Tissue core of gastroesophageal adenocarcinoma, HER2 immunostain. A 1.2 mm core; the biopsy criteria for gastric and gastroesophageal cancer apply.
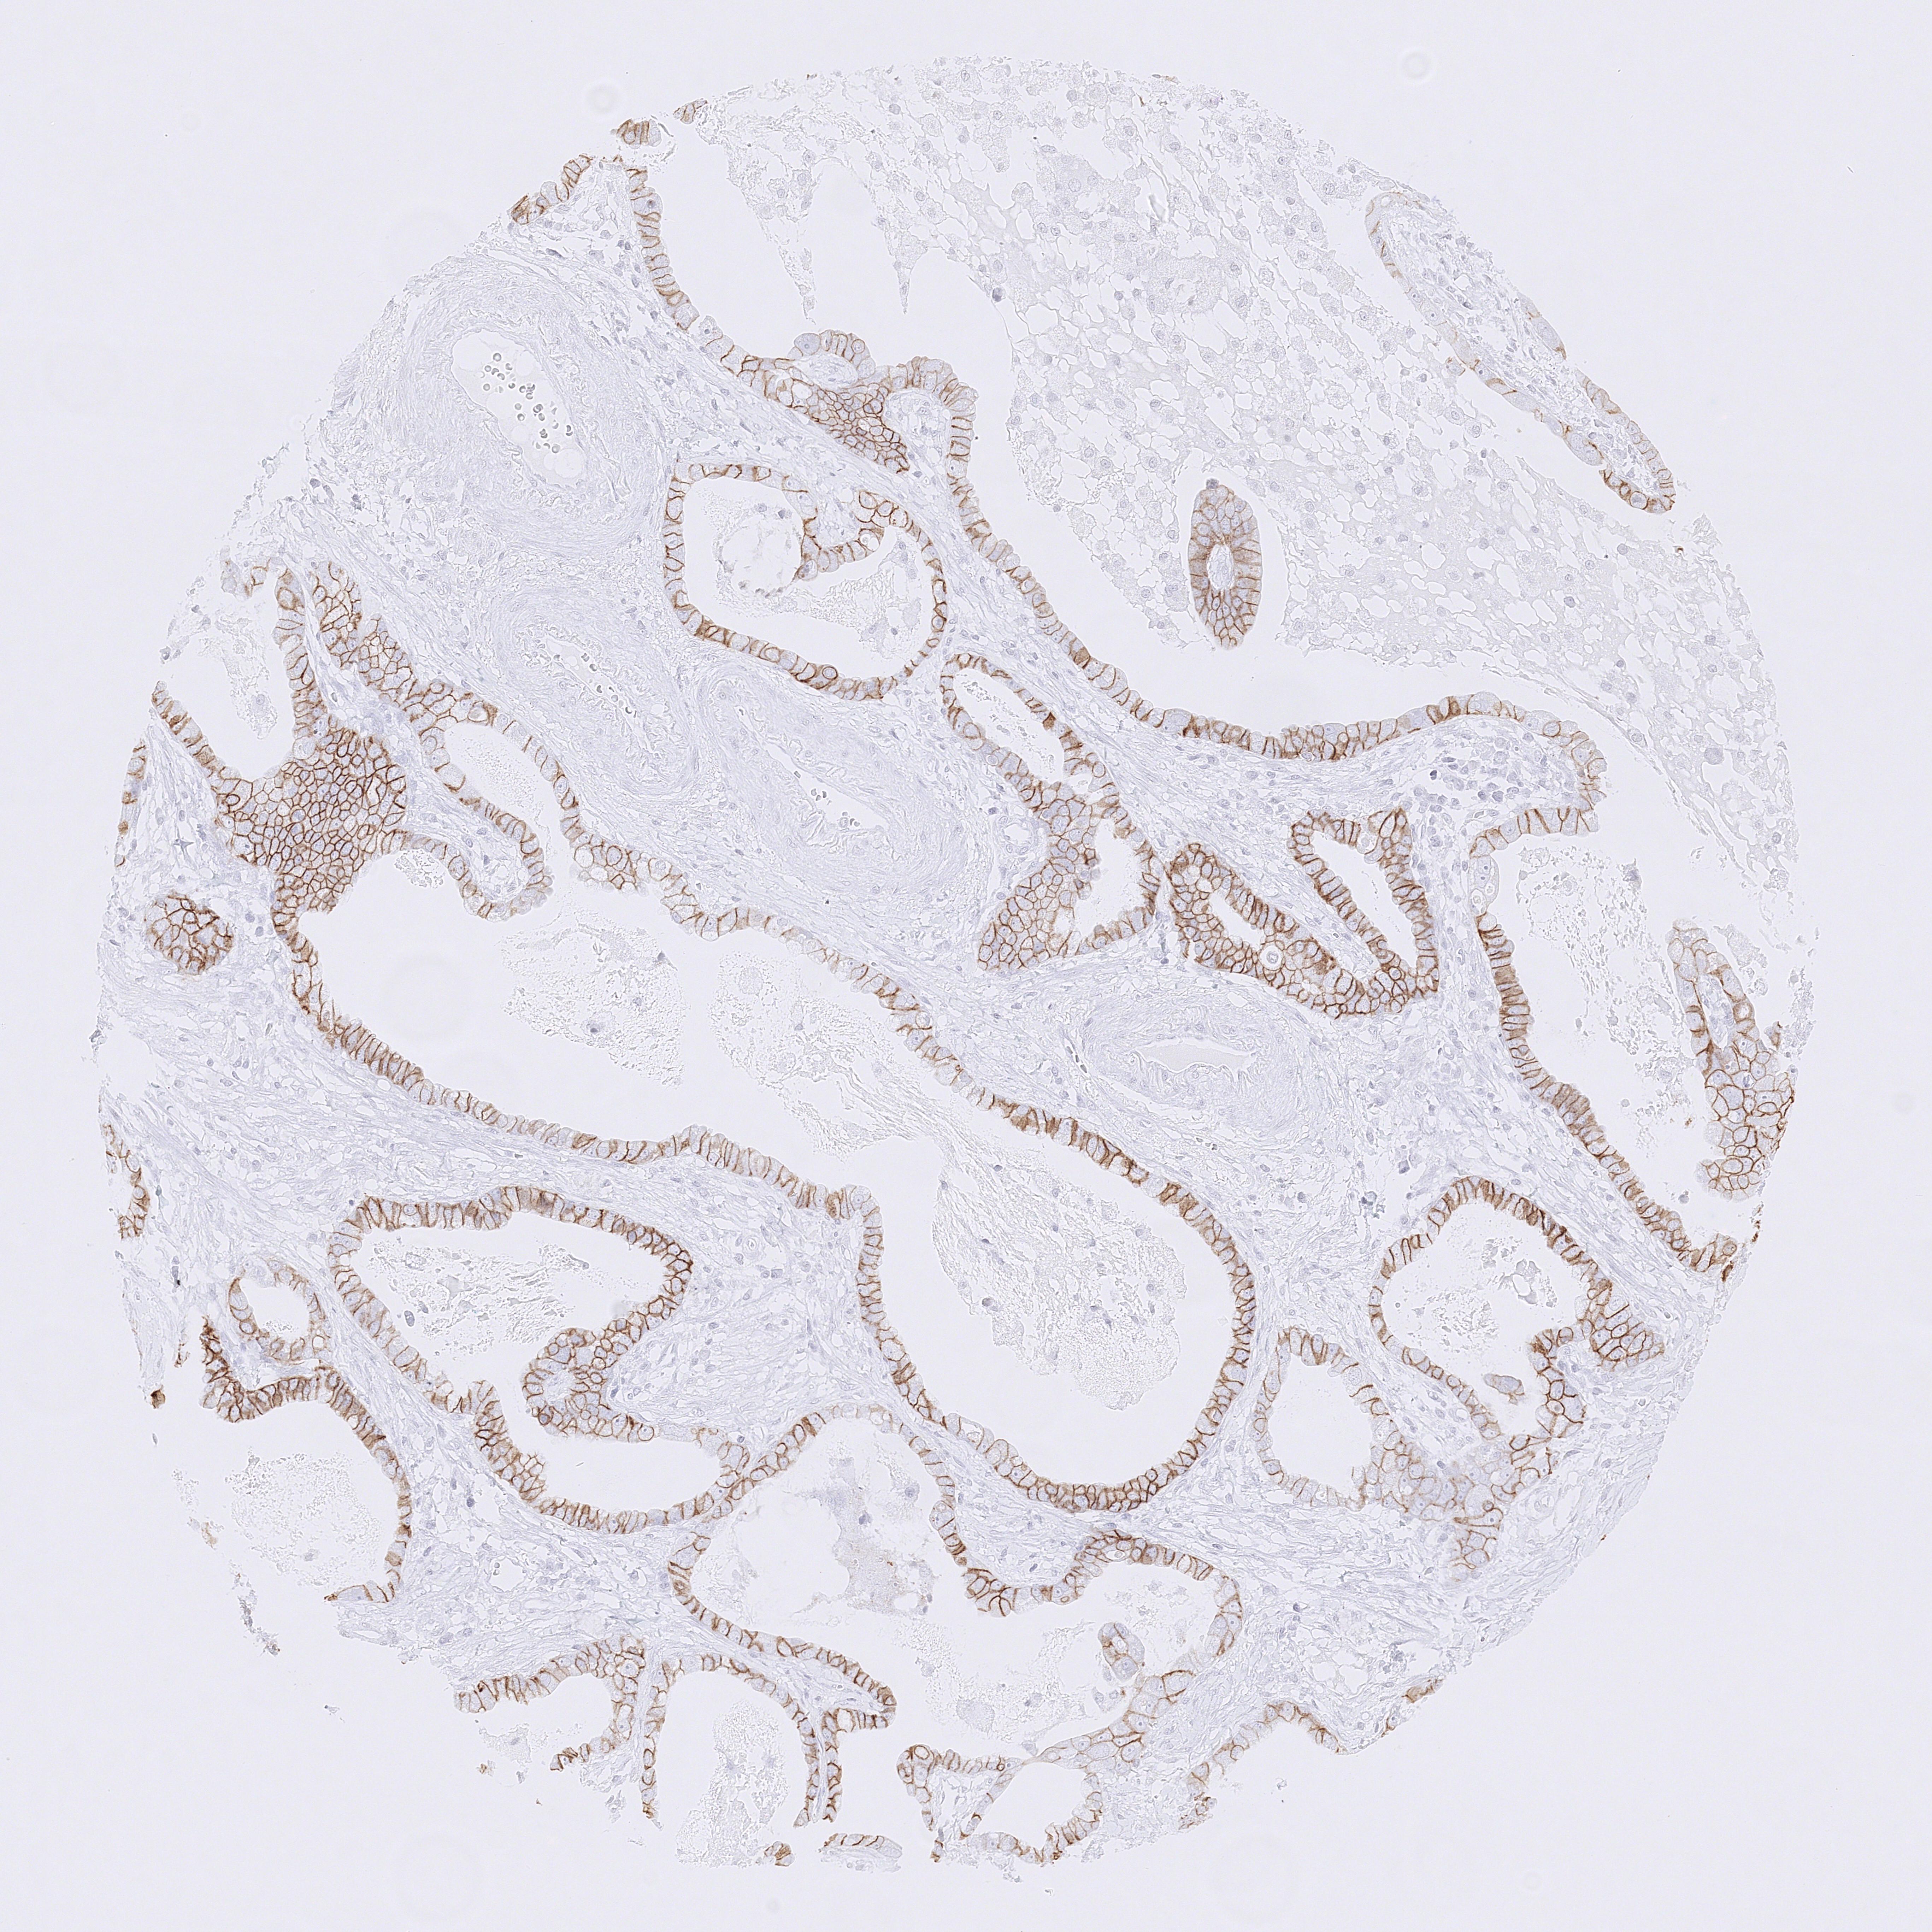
{"her2_ihc_score": "2+", "interpretation": "equivocal"}
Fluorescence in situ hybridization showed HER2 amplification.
IHC 2+ with this result gives a final HER2 status of positive.